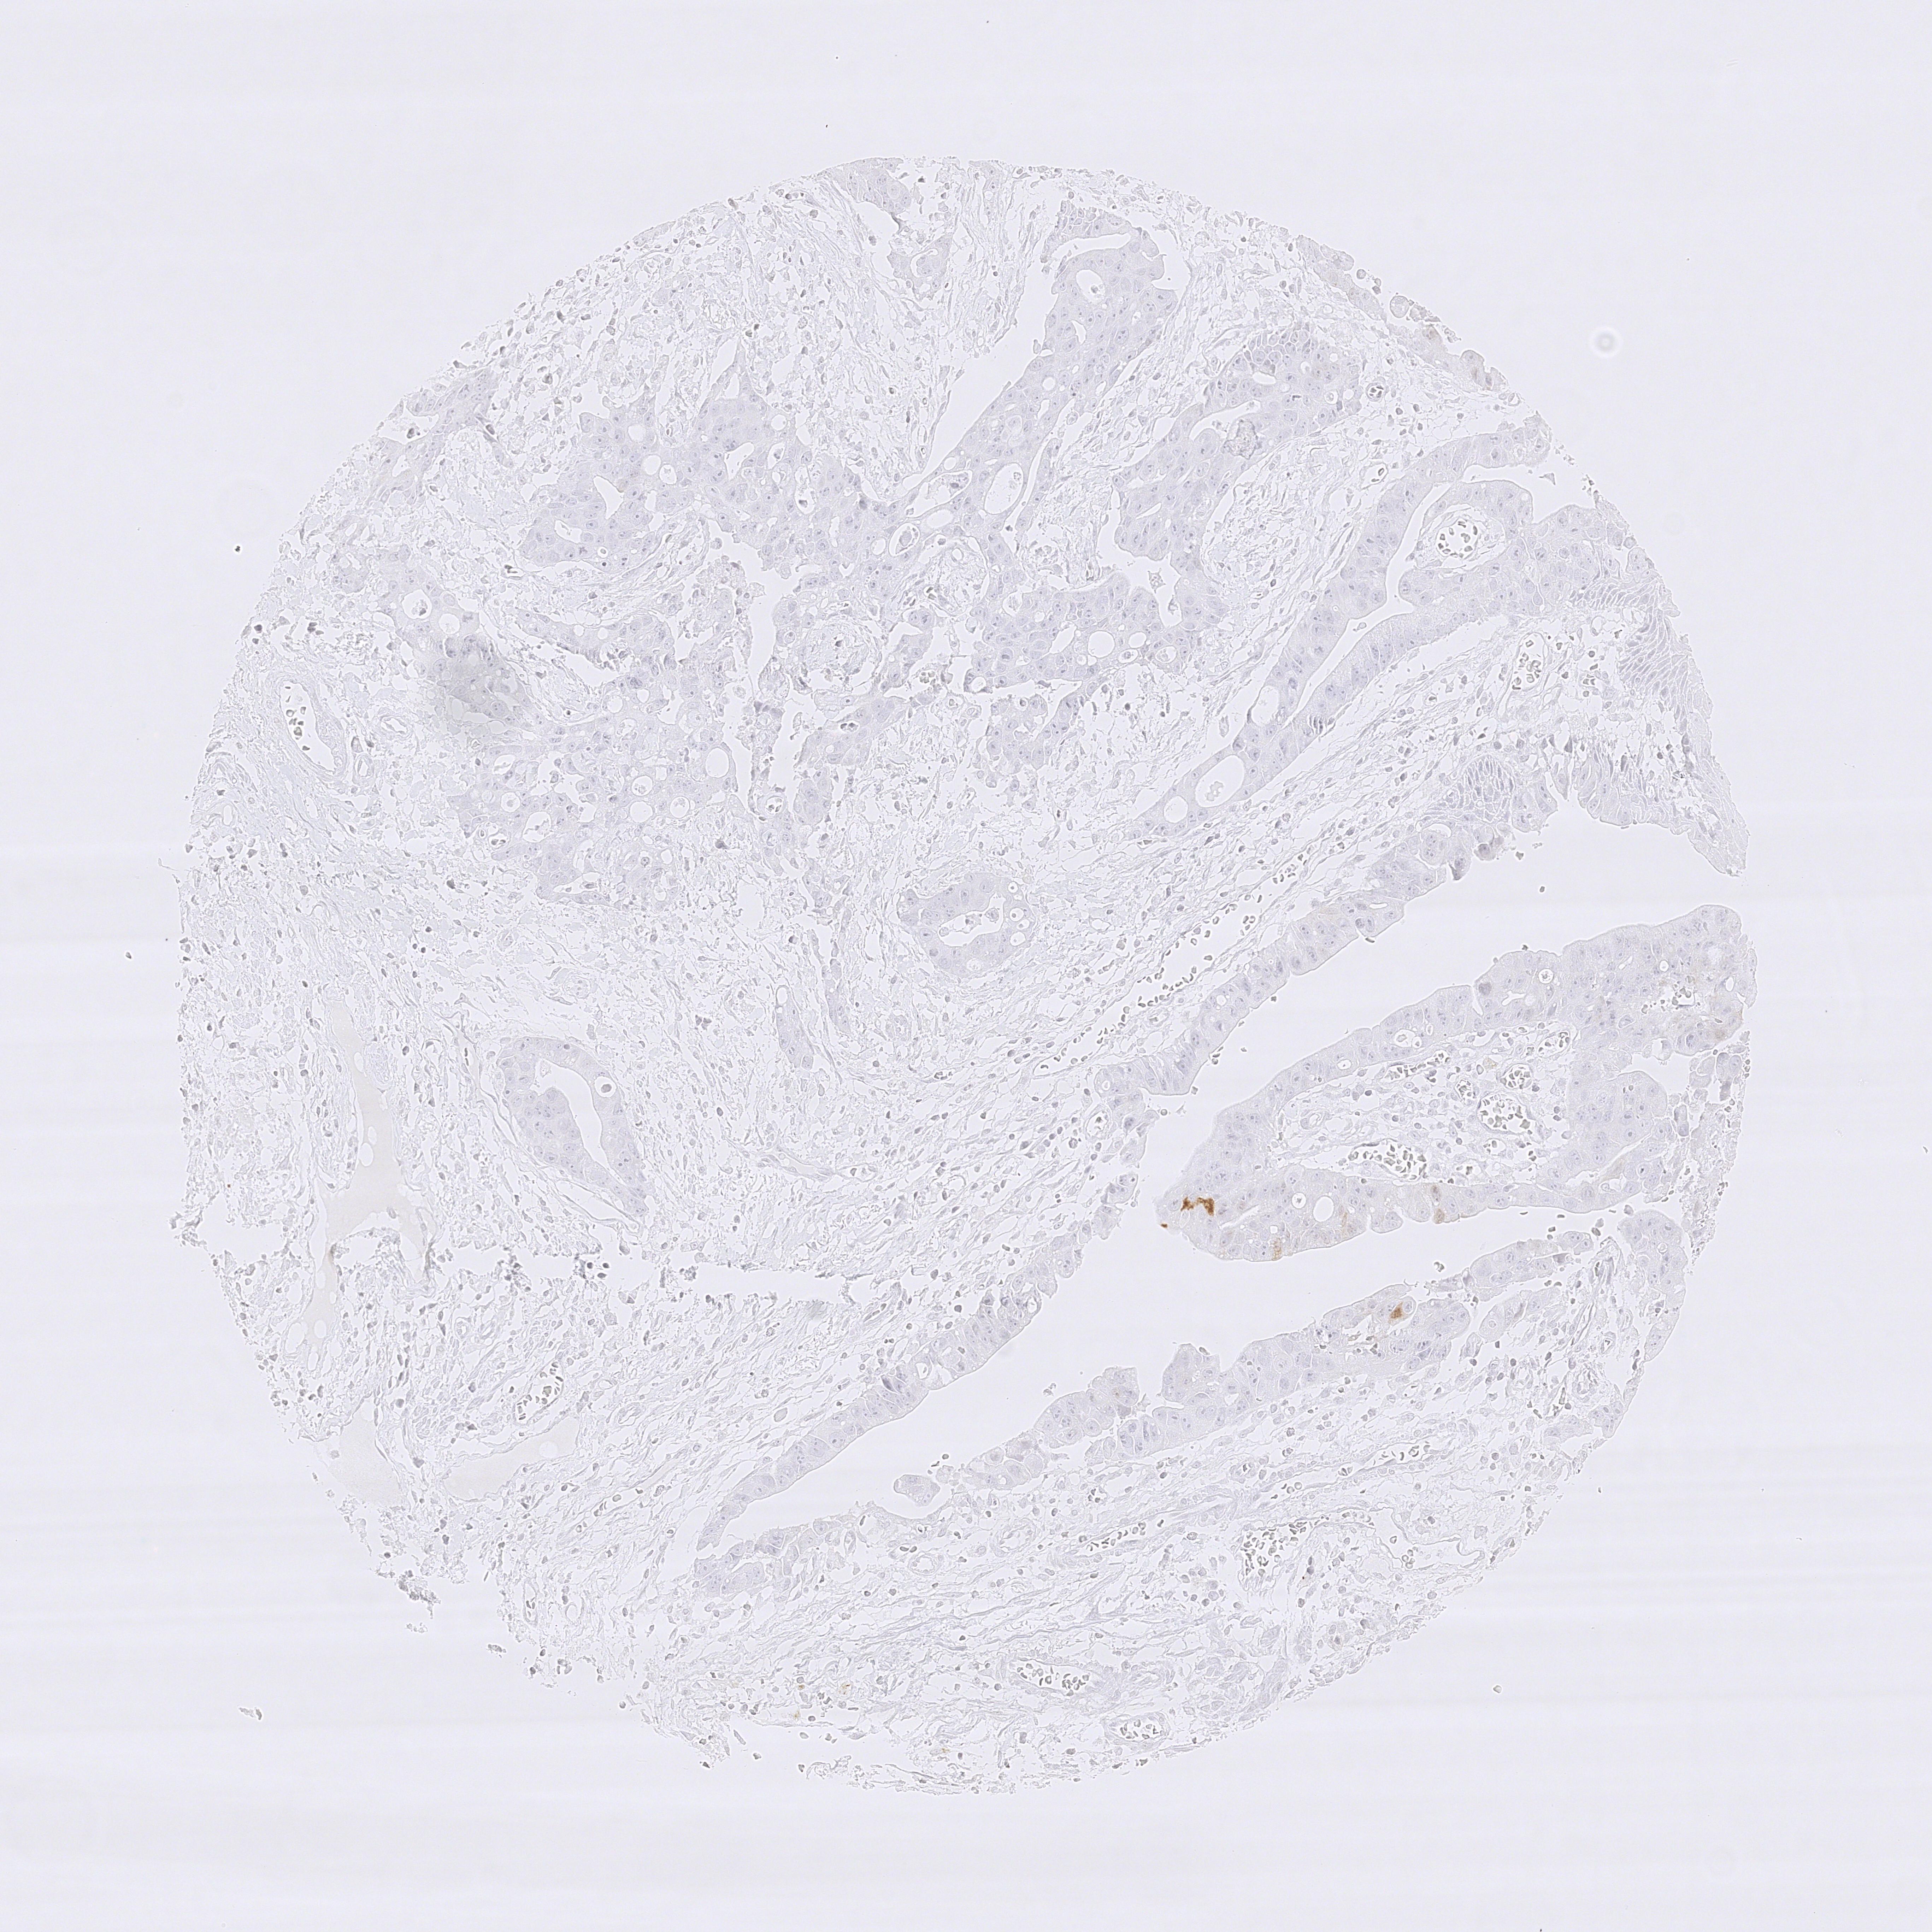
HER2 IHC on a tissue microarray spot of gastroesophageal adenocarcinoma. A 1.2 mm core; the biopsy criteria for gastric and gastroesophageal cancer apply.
HER2 score: 0
Interpretation: negative